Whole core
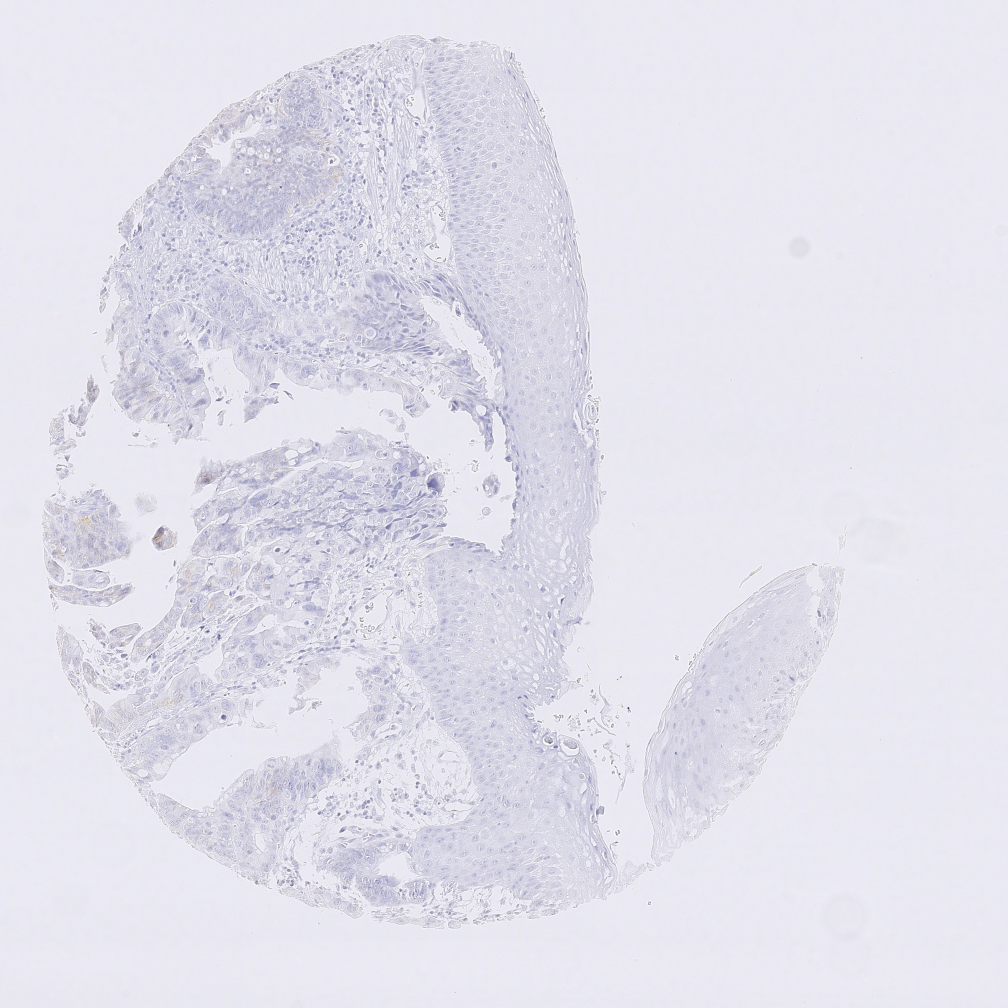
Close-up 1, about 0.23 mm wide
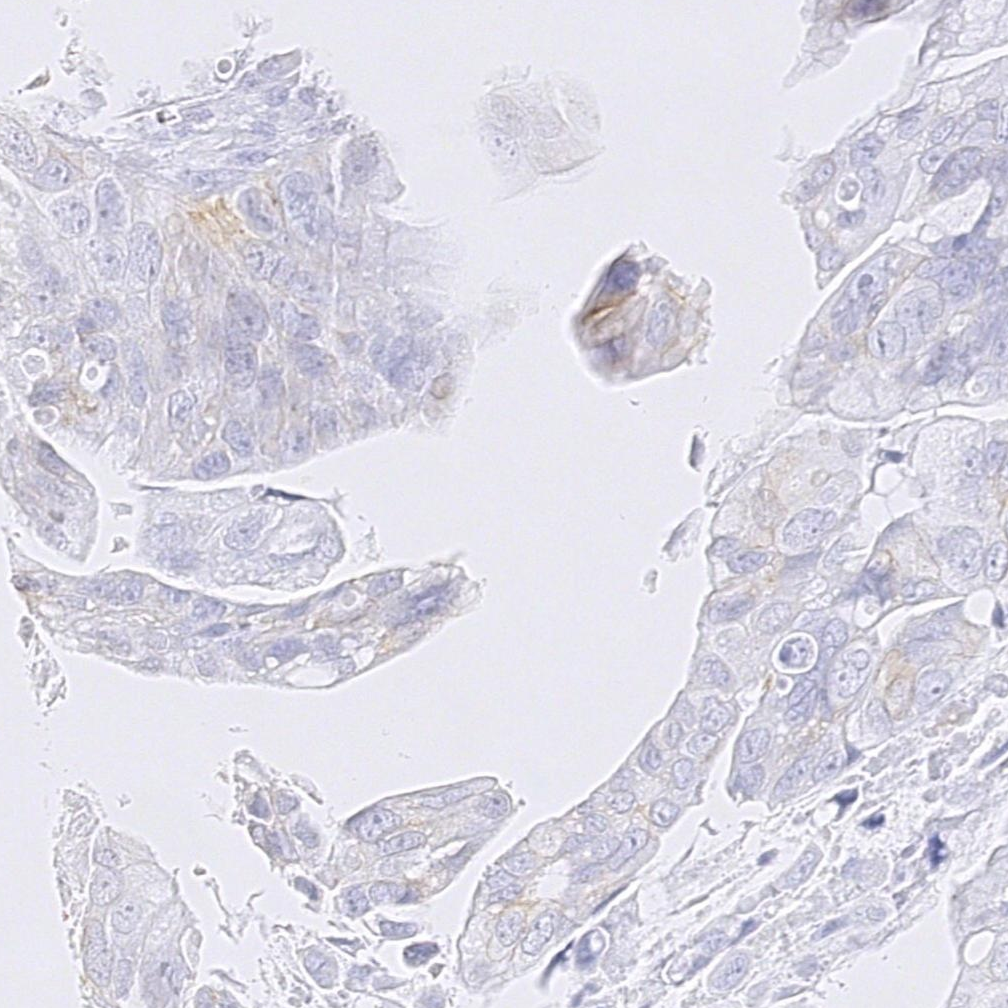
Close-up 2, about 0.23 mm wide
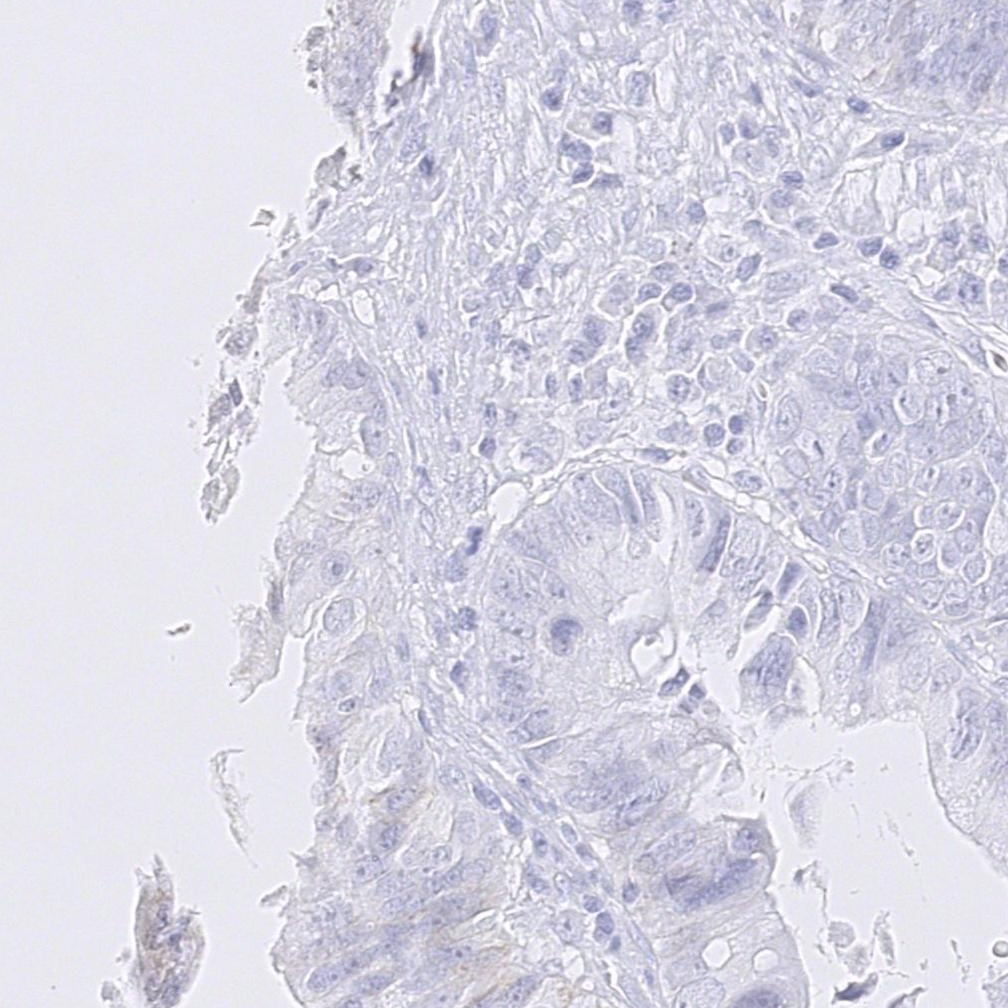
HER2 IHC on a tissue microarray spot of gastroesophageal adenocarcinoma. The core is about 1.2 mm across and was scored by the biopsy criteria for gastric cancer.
{"her2_ihc_score": "0", "interpretation": "negative"}